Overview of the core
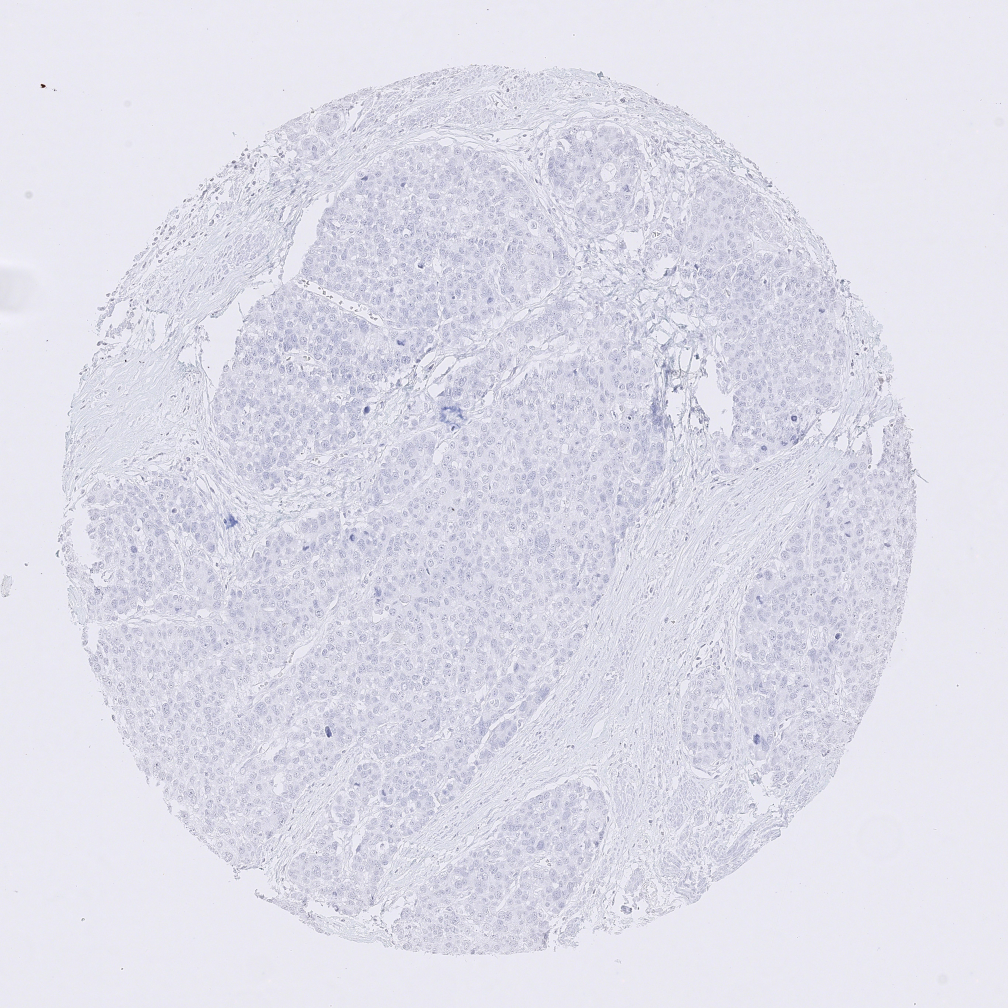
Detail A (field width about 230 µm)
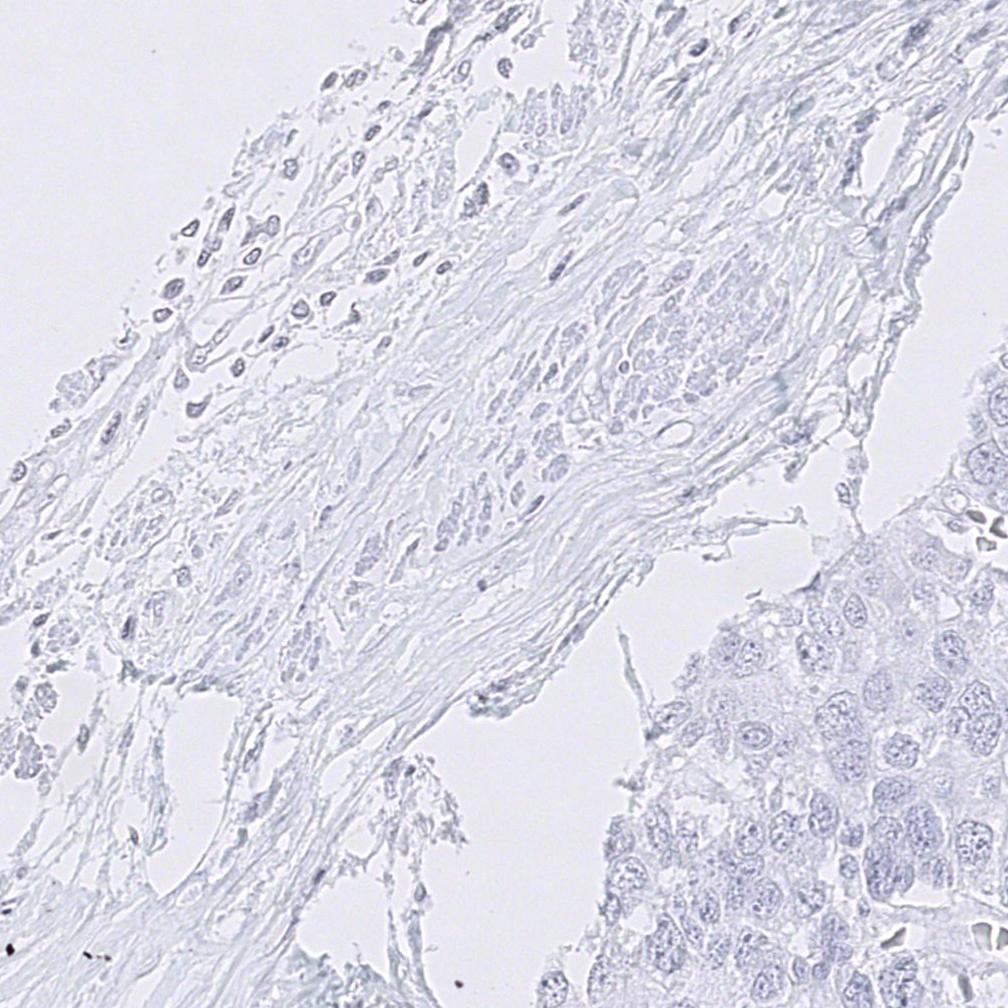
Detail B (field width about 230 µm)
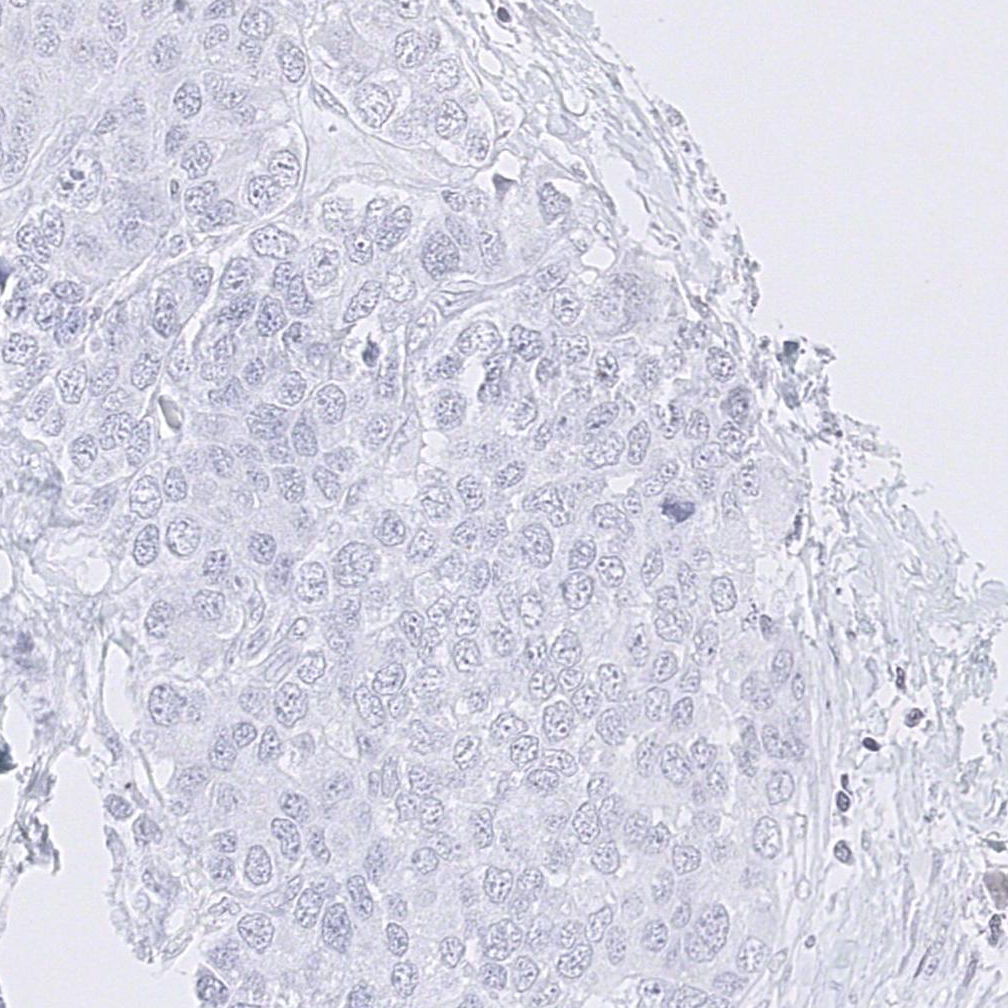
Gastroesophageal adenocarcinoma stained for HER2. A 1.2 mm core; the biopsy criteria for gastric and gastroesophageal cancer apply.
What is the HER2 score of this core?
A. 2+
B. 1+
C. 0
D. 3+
C. 0